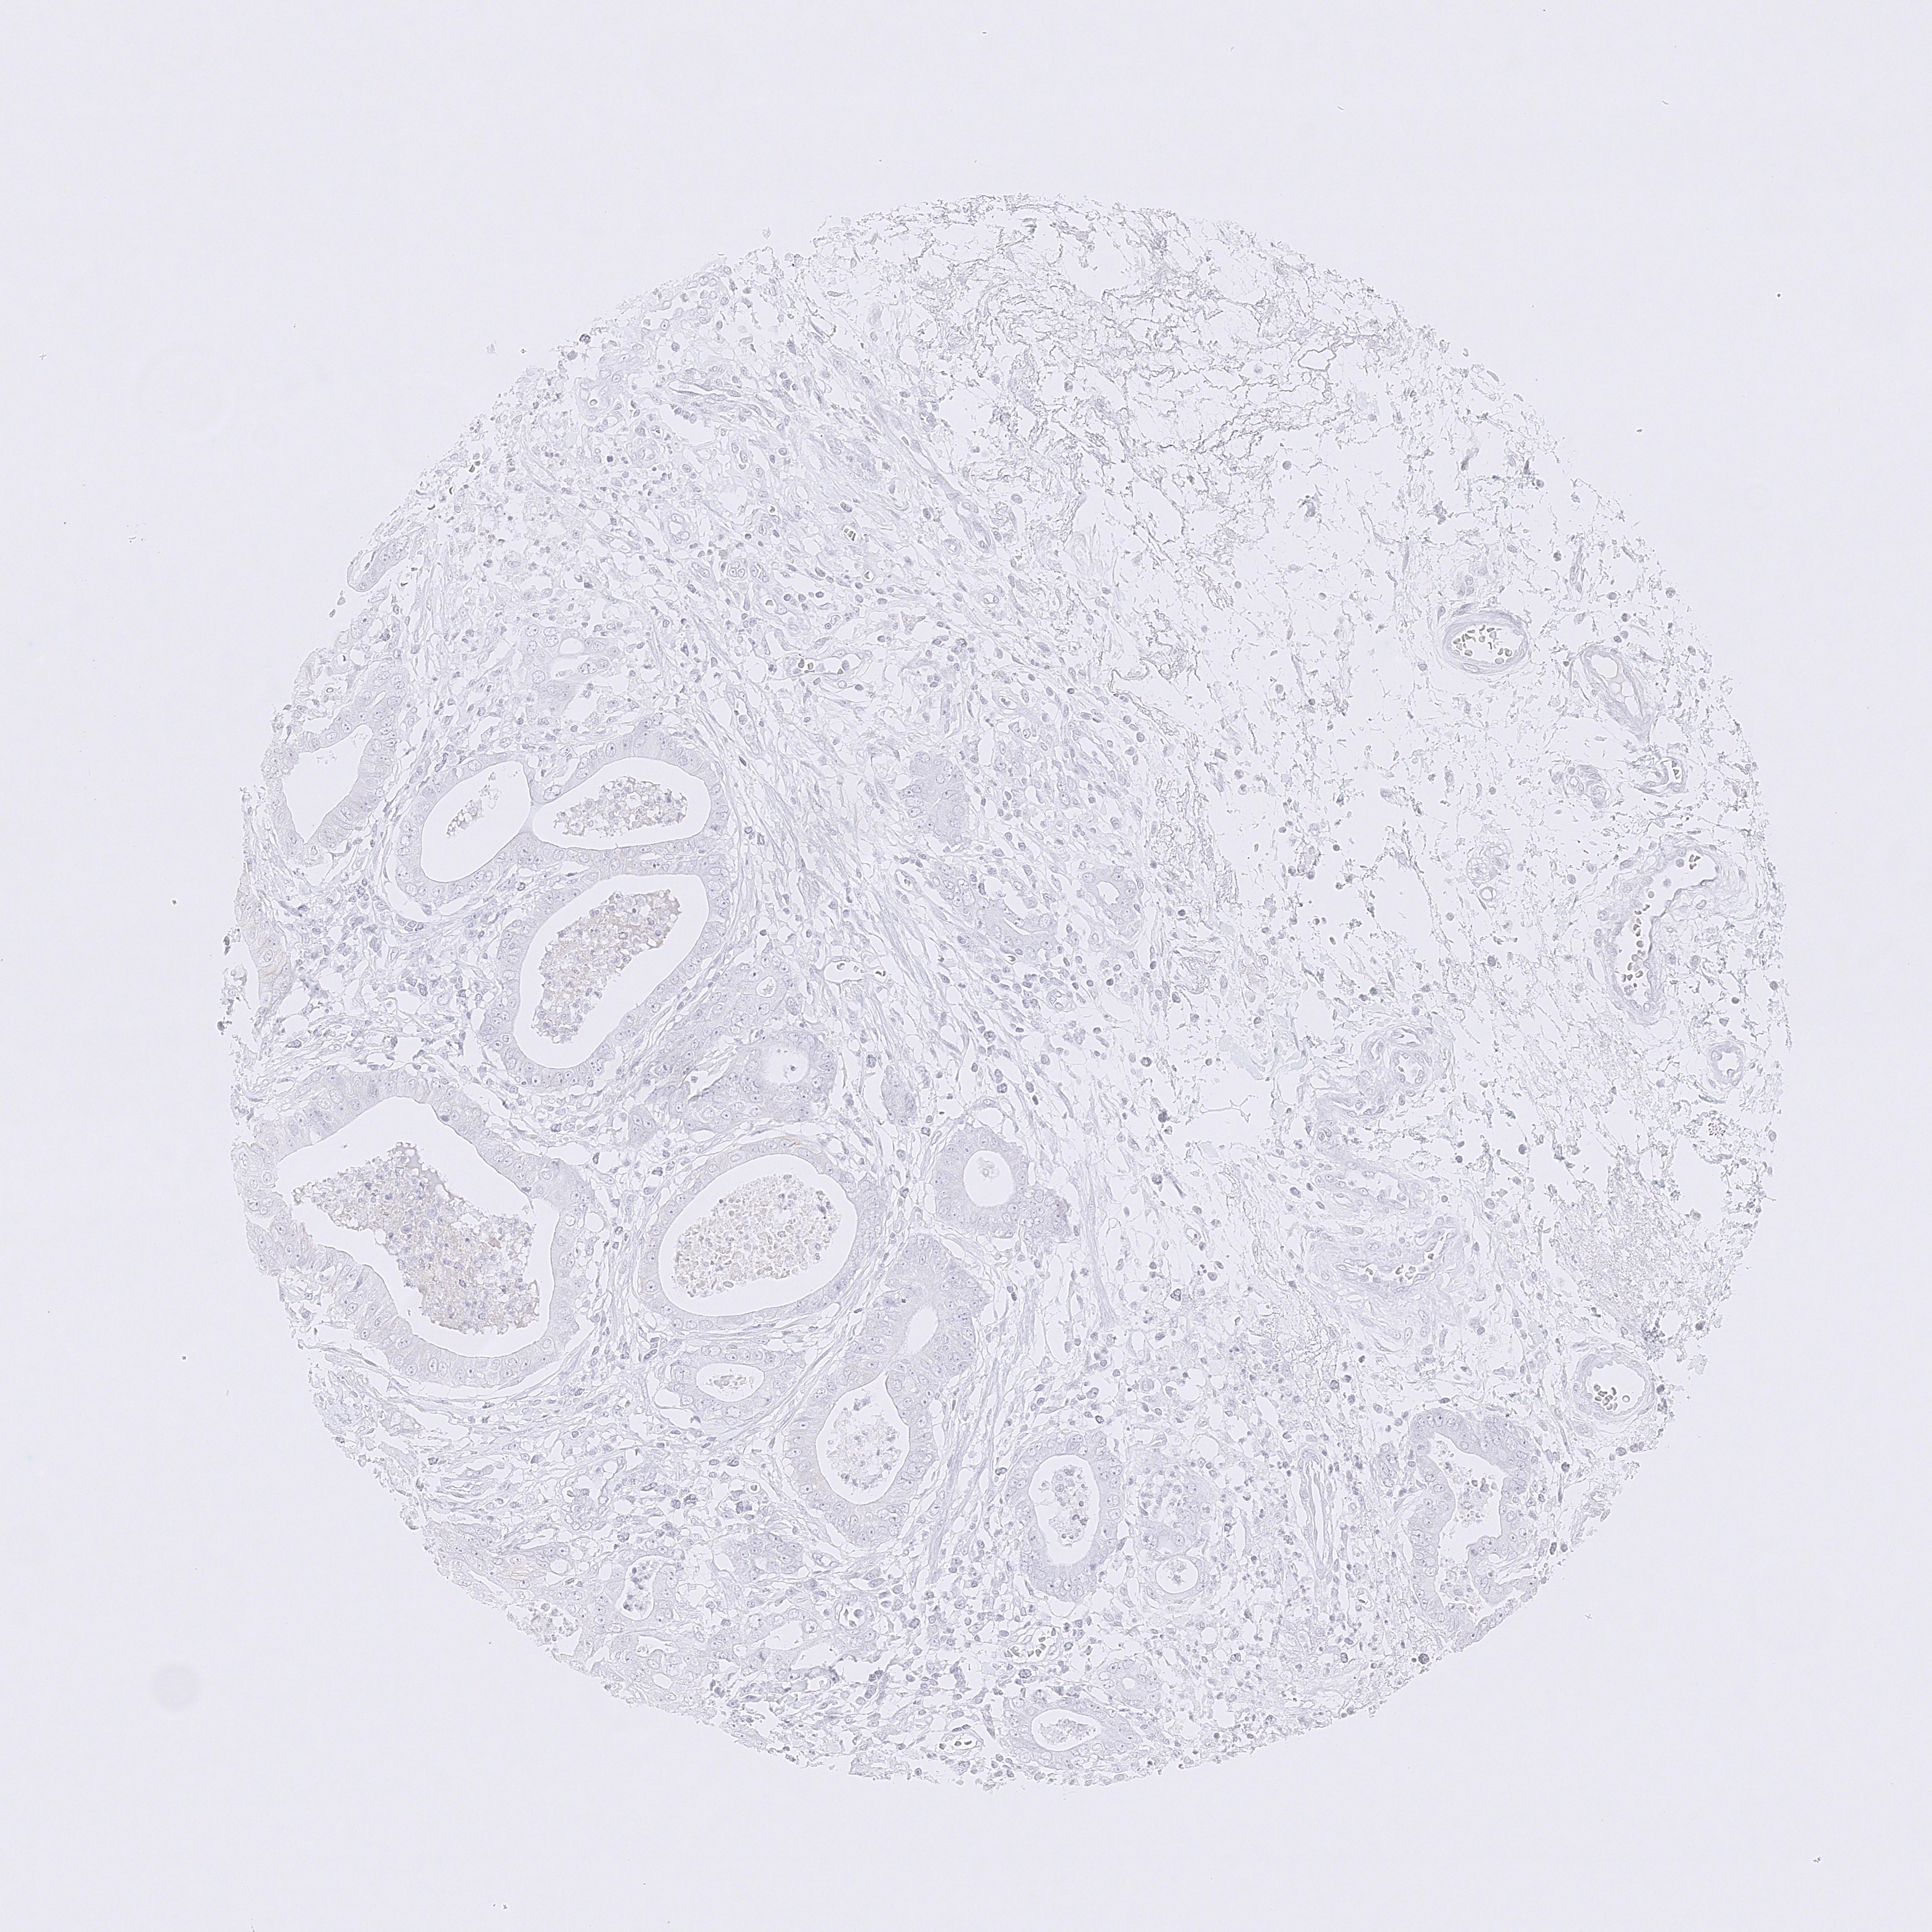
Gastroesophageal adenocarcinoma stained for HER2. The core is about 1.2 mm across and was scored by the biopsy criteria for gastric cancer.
HER2 score: 0
Interpretation: negative